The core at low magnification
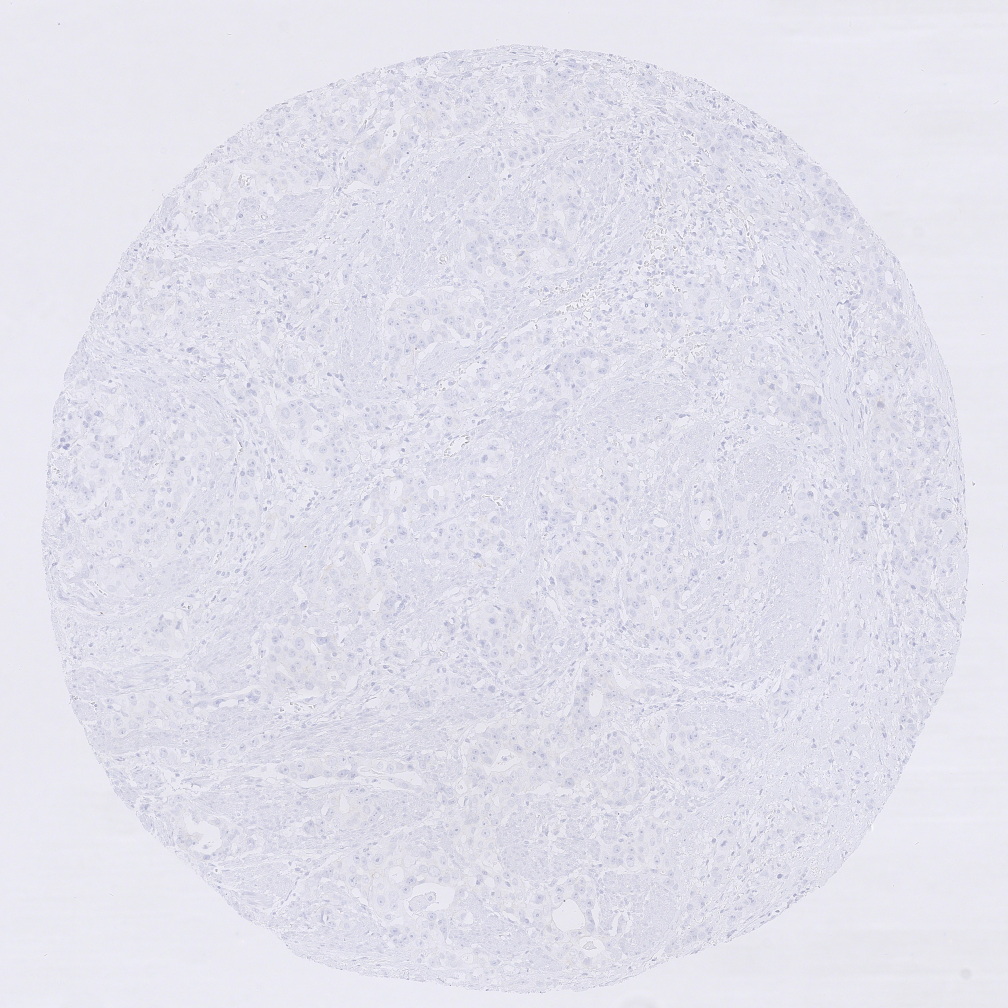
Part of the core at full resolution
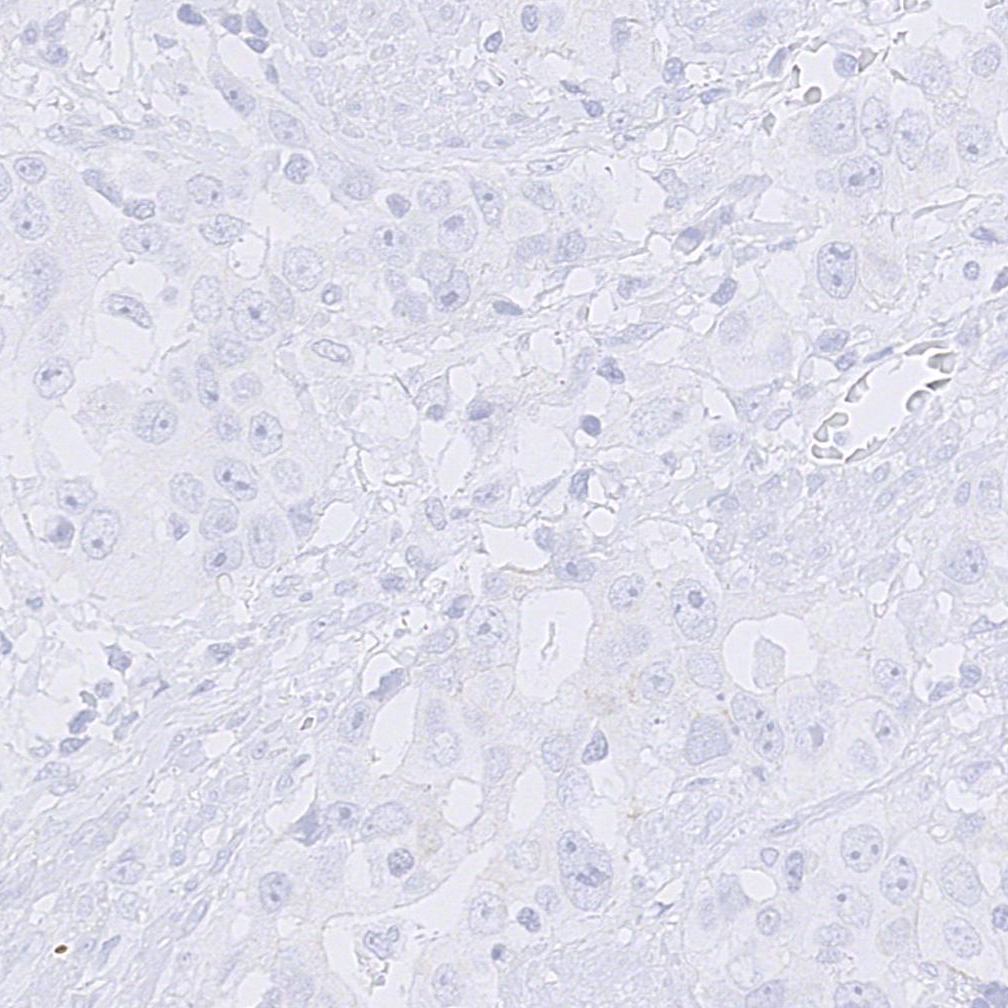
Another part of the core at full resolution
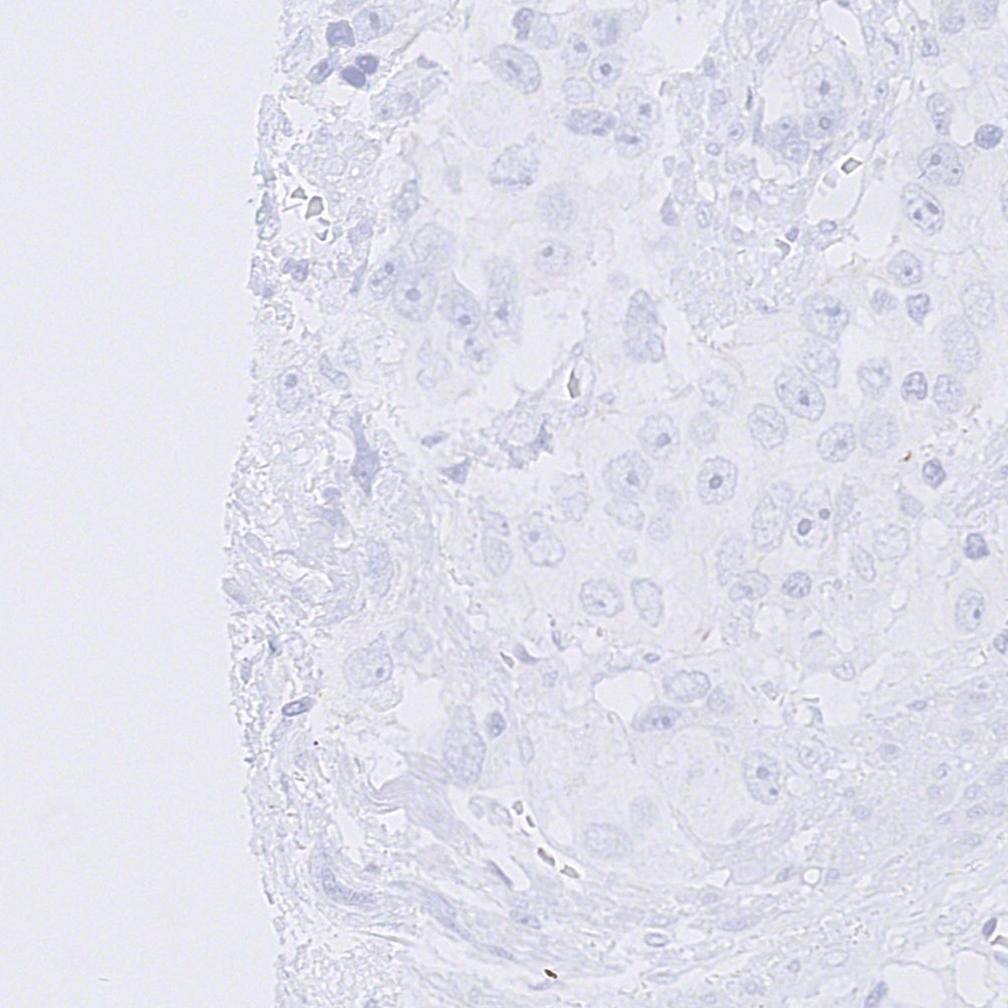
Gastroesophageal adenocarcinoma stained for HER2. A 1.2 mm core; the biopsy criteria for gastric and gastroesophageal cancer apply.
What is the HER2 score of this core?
Score 0, which is negative.